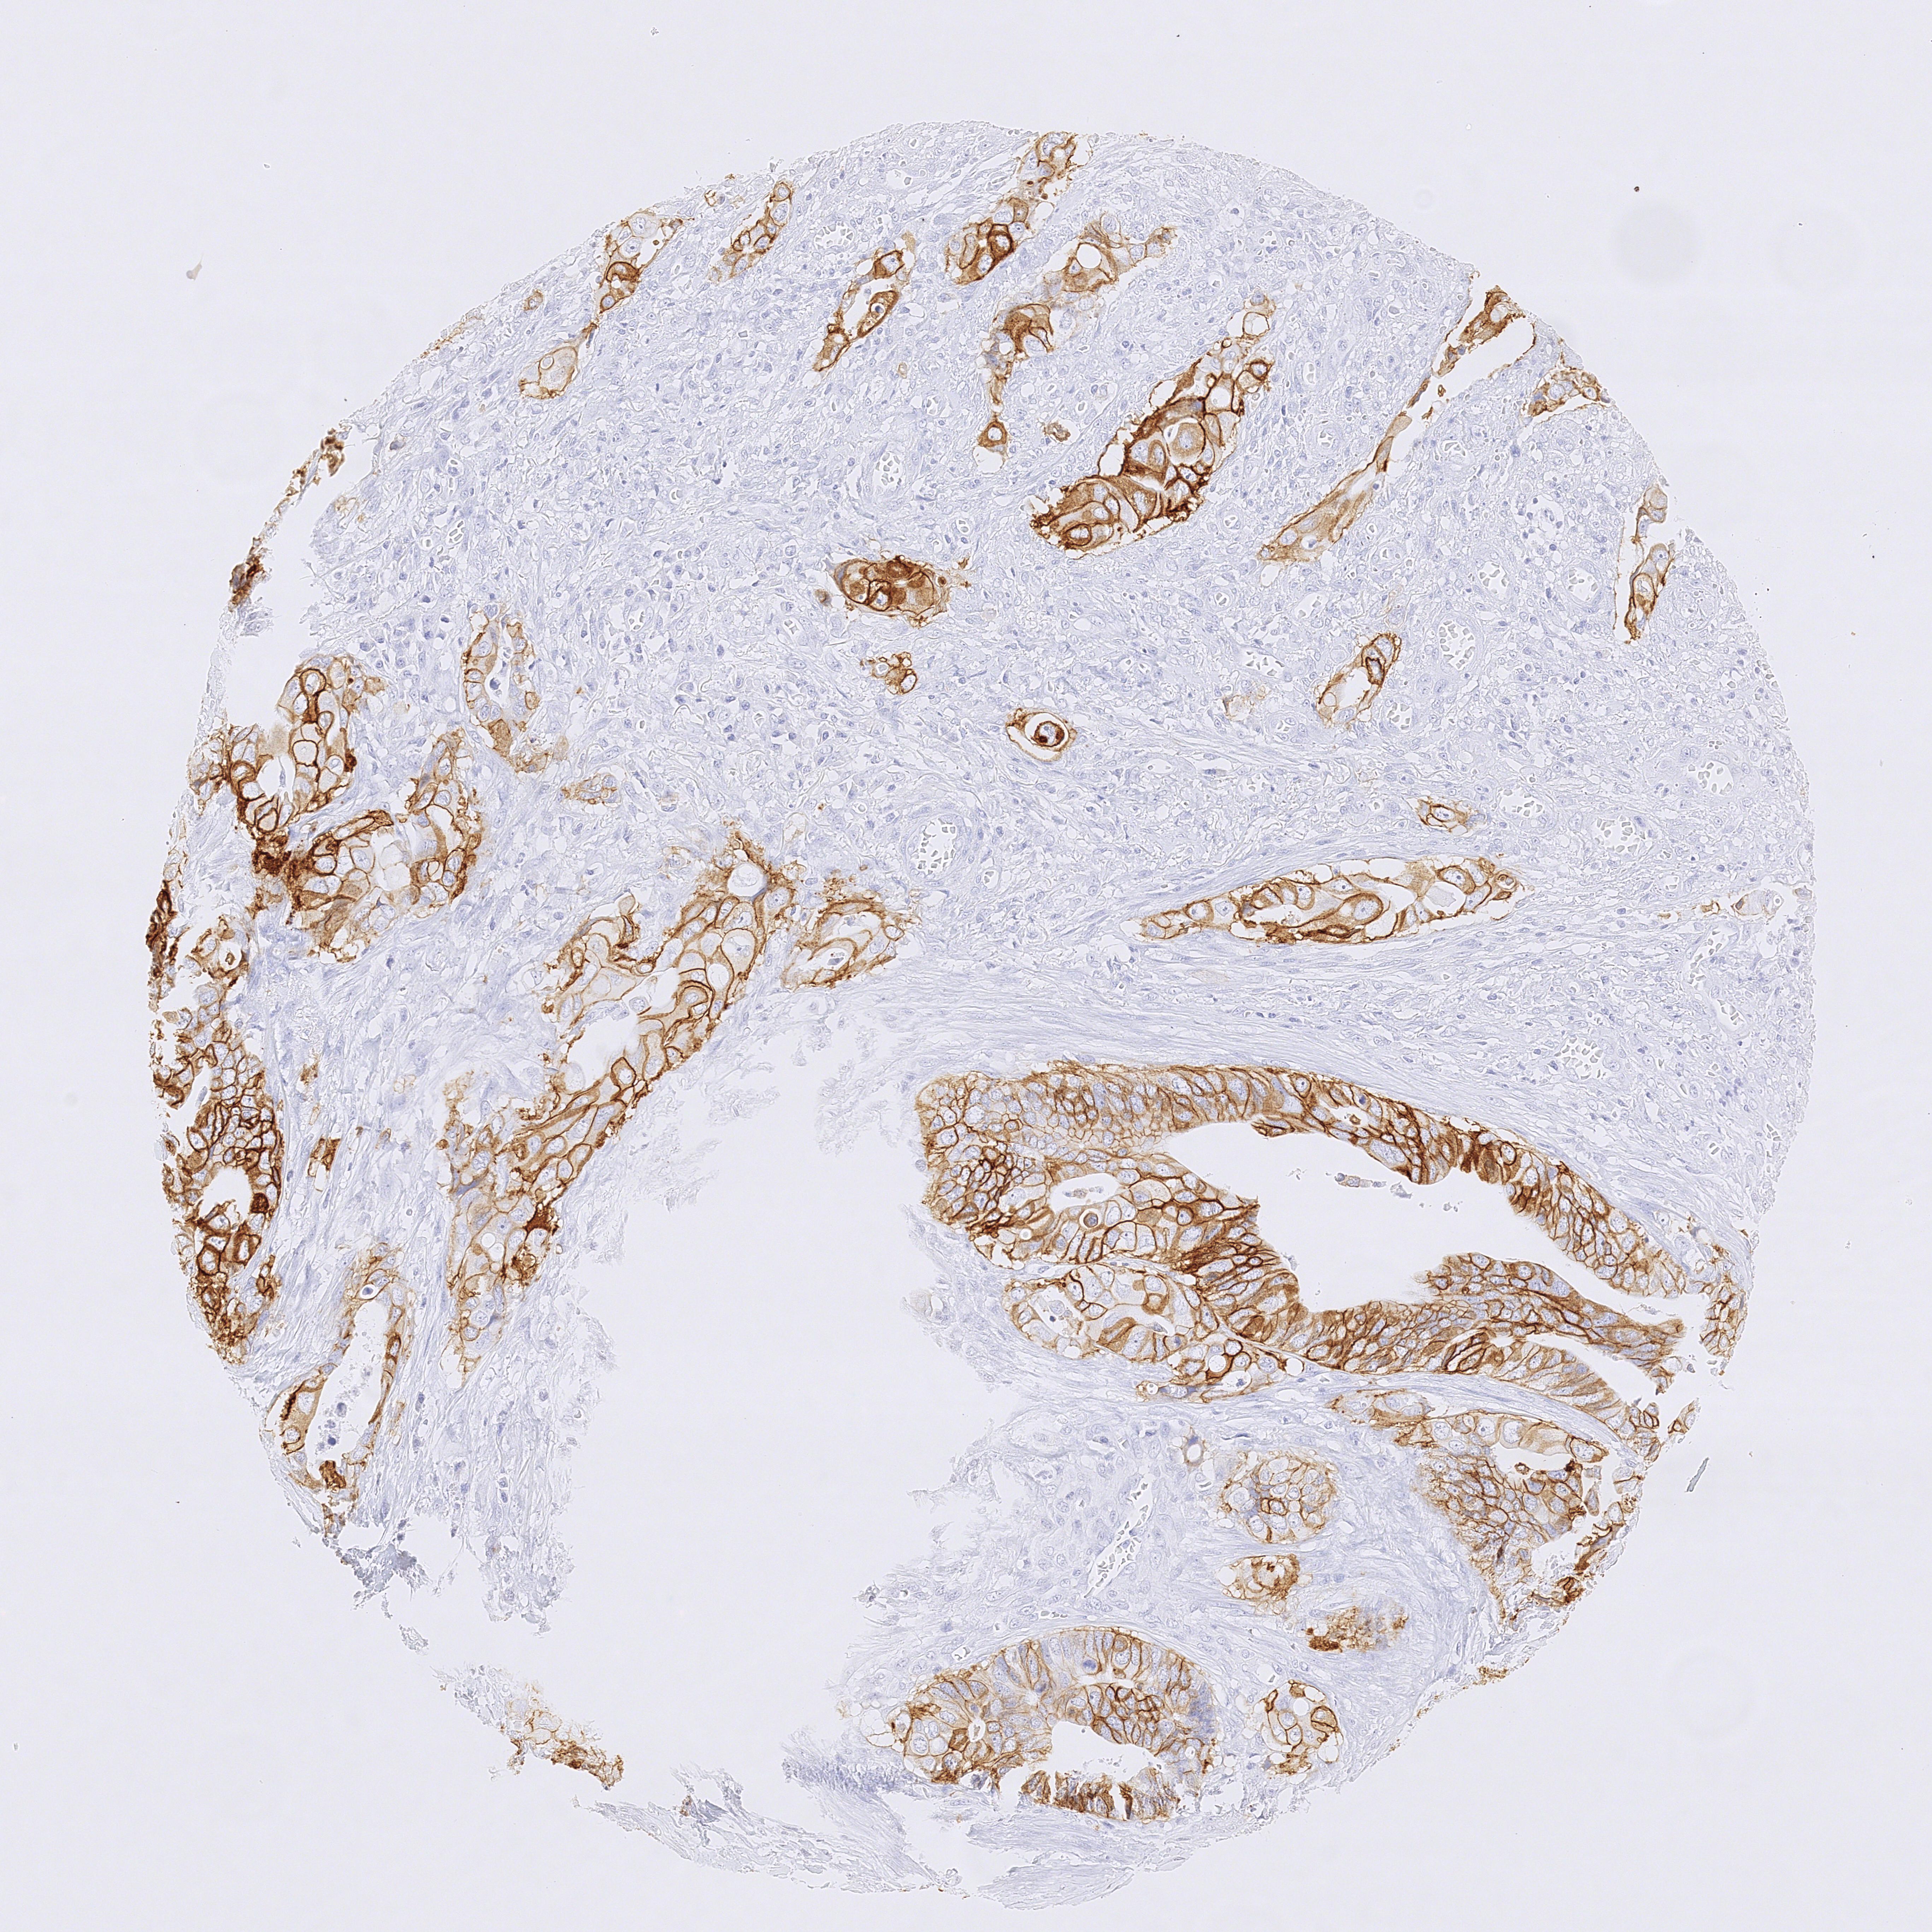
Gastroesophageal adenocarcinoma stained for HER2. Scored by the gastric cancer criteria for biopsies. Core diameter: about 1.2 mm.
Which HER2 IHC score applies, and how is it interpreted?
Positive for HER2 by immunohistochemistry (score 3+).